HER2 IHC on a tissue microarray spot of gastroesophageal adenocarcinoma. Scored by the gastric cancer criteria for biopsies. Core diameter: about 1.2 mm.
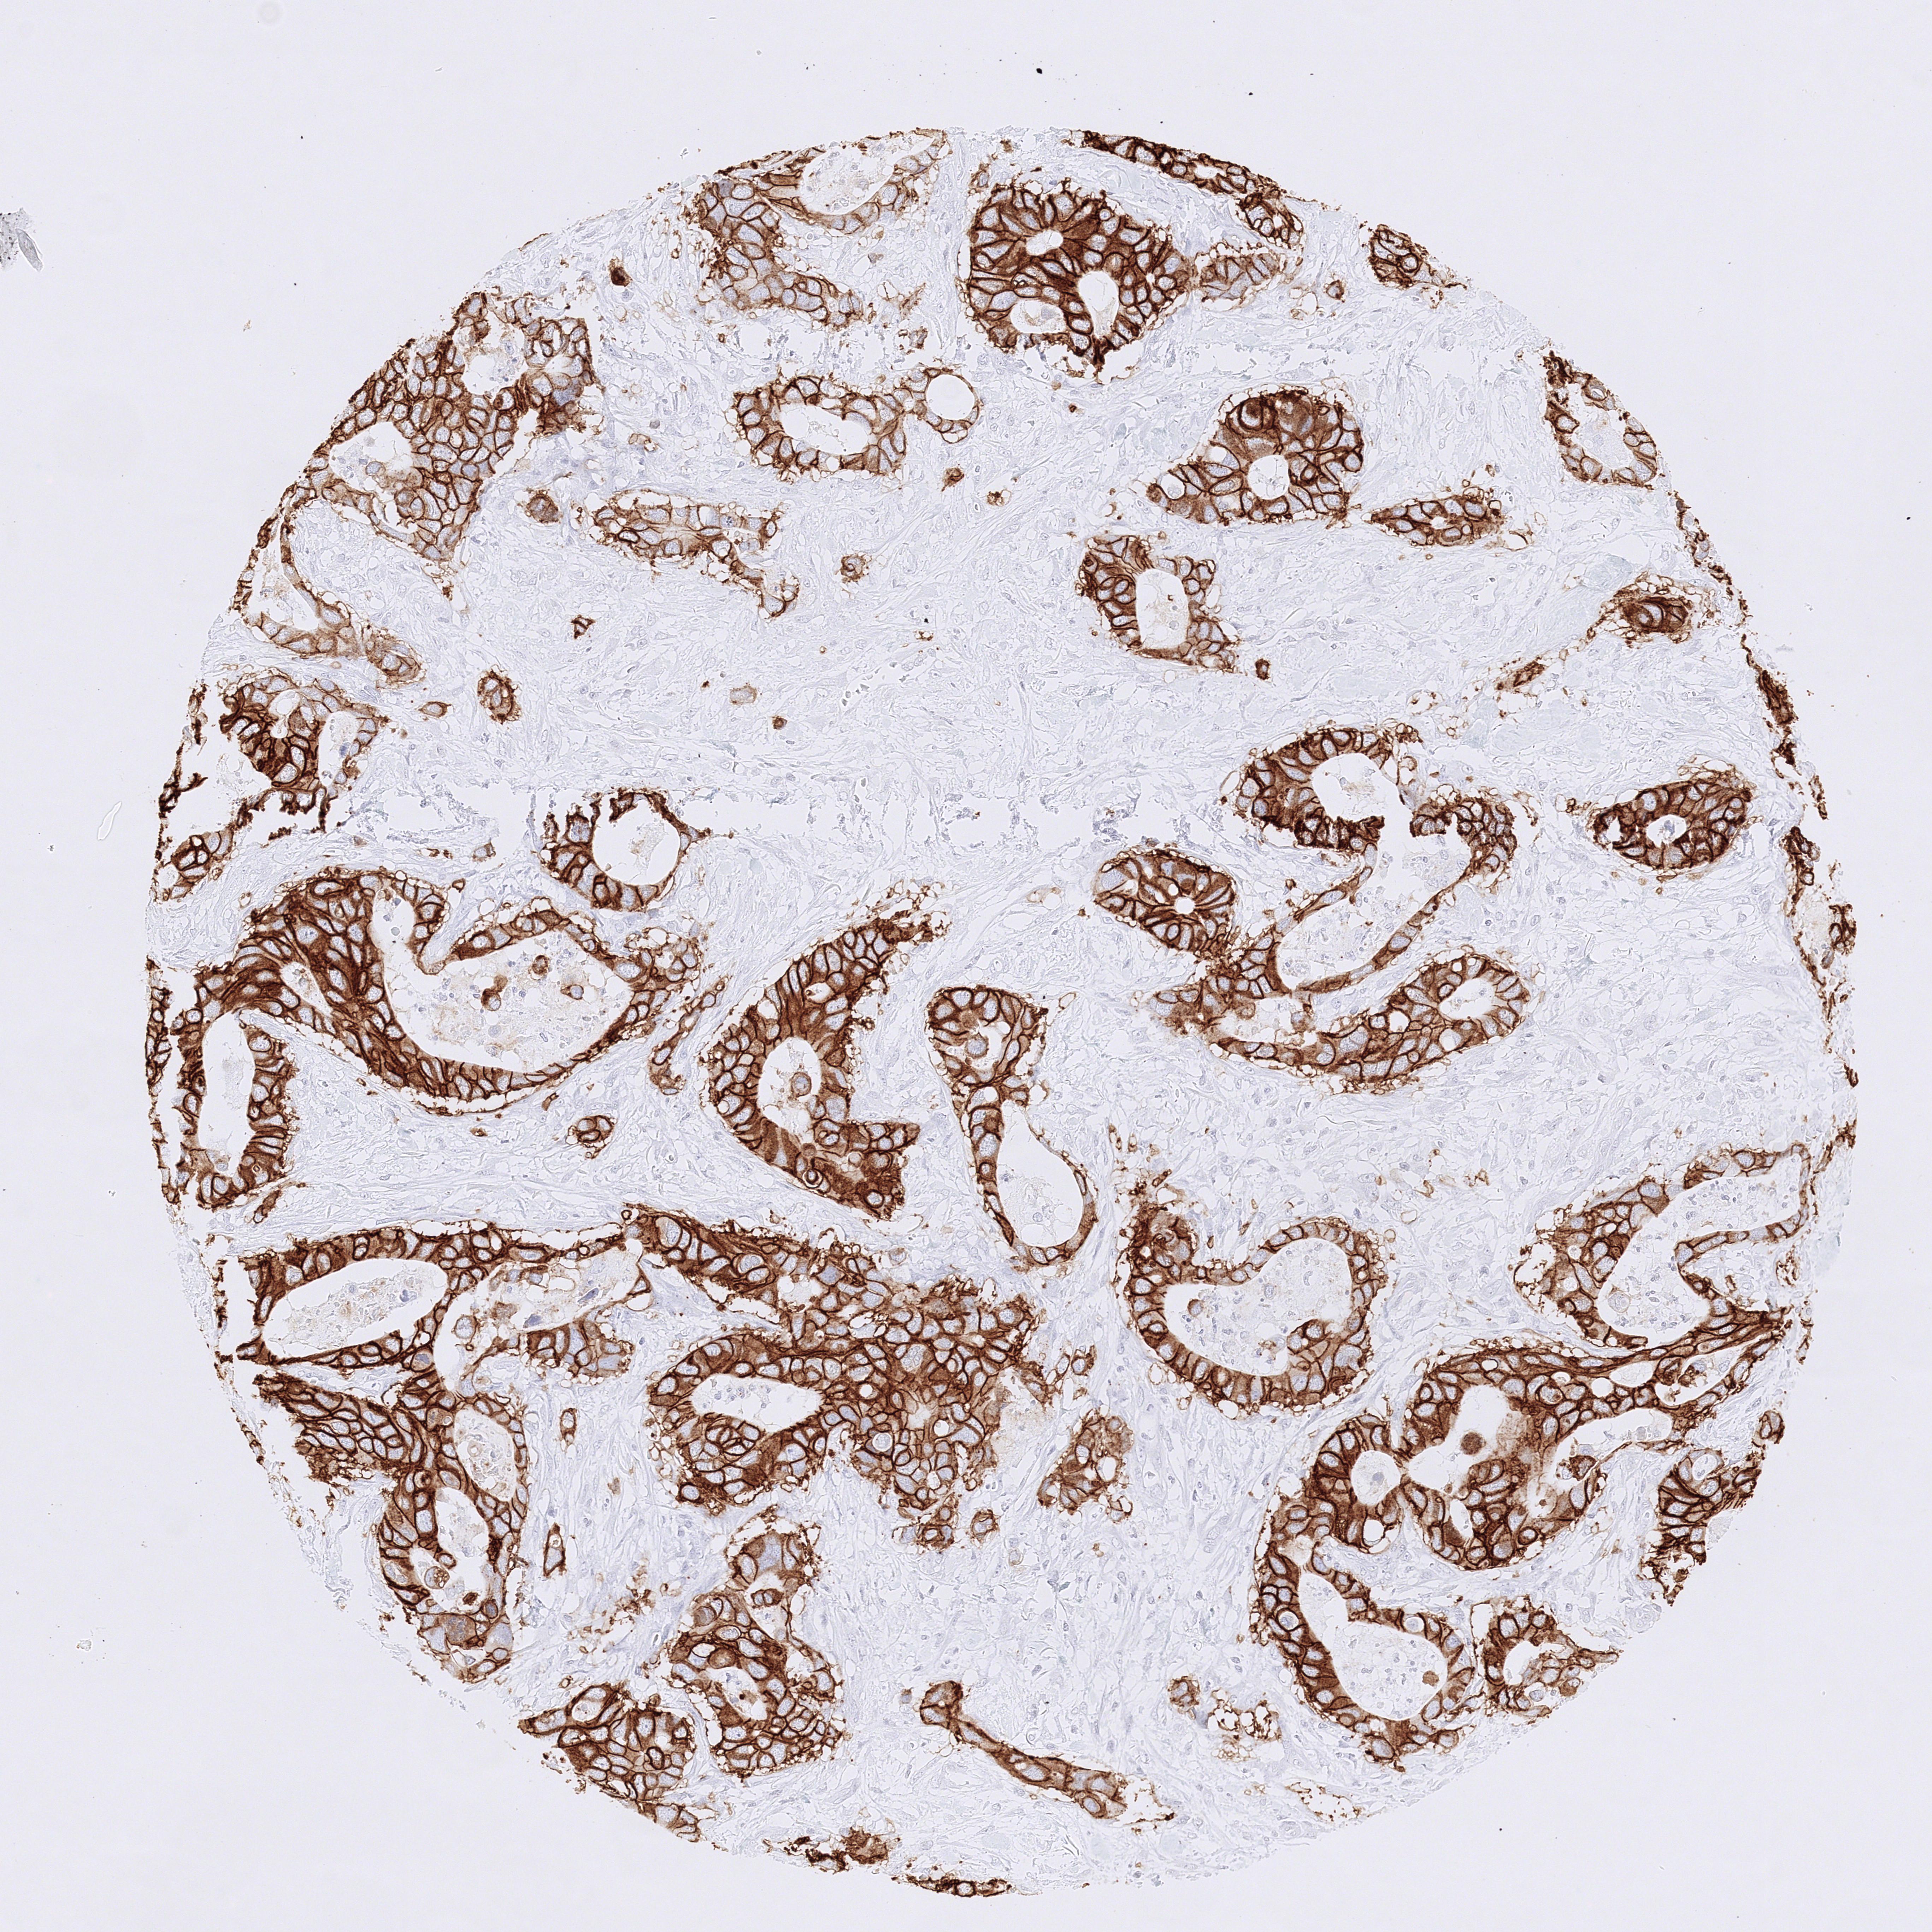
HER2 IHC score: 3+
Interpretation: positive